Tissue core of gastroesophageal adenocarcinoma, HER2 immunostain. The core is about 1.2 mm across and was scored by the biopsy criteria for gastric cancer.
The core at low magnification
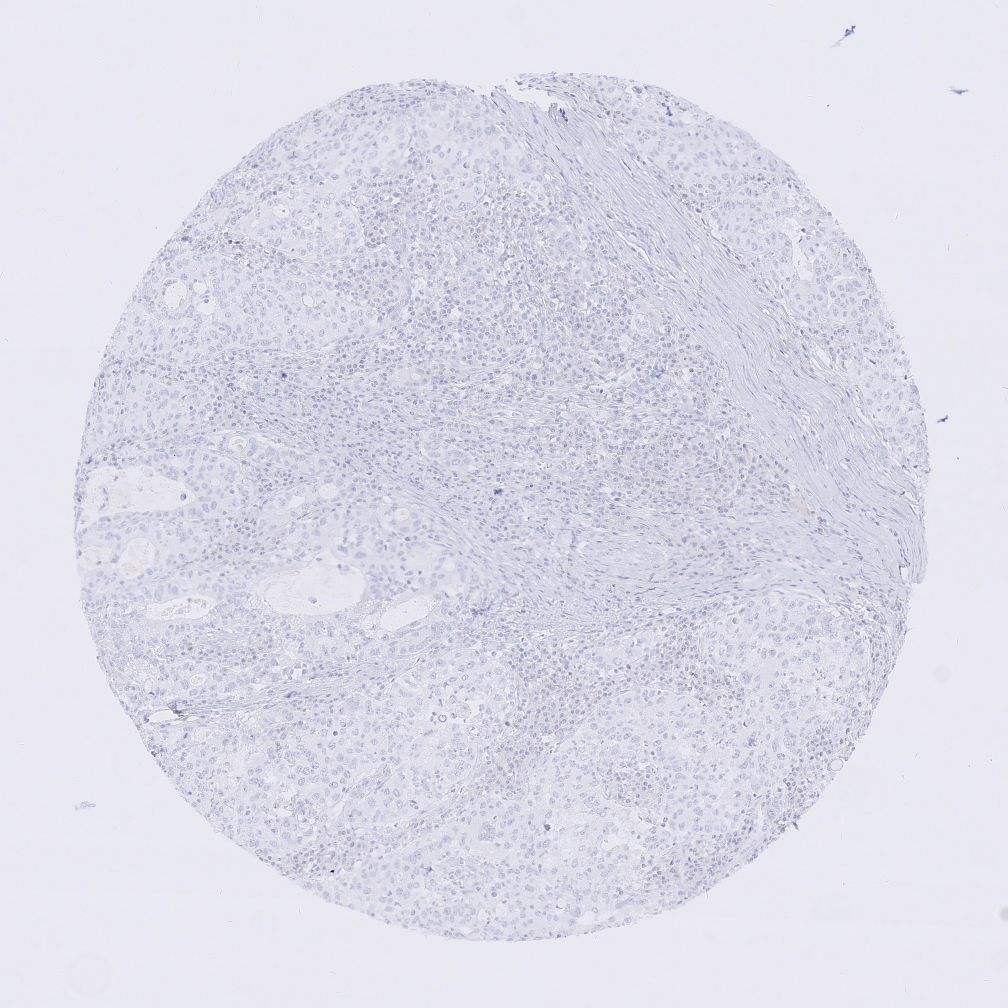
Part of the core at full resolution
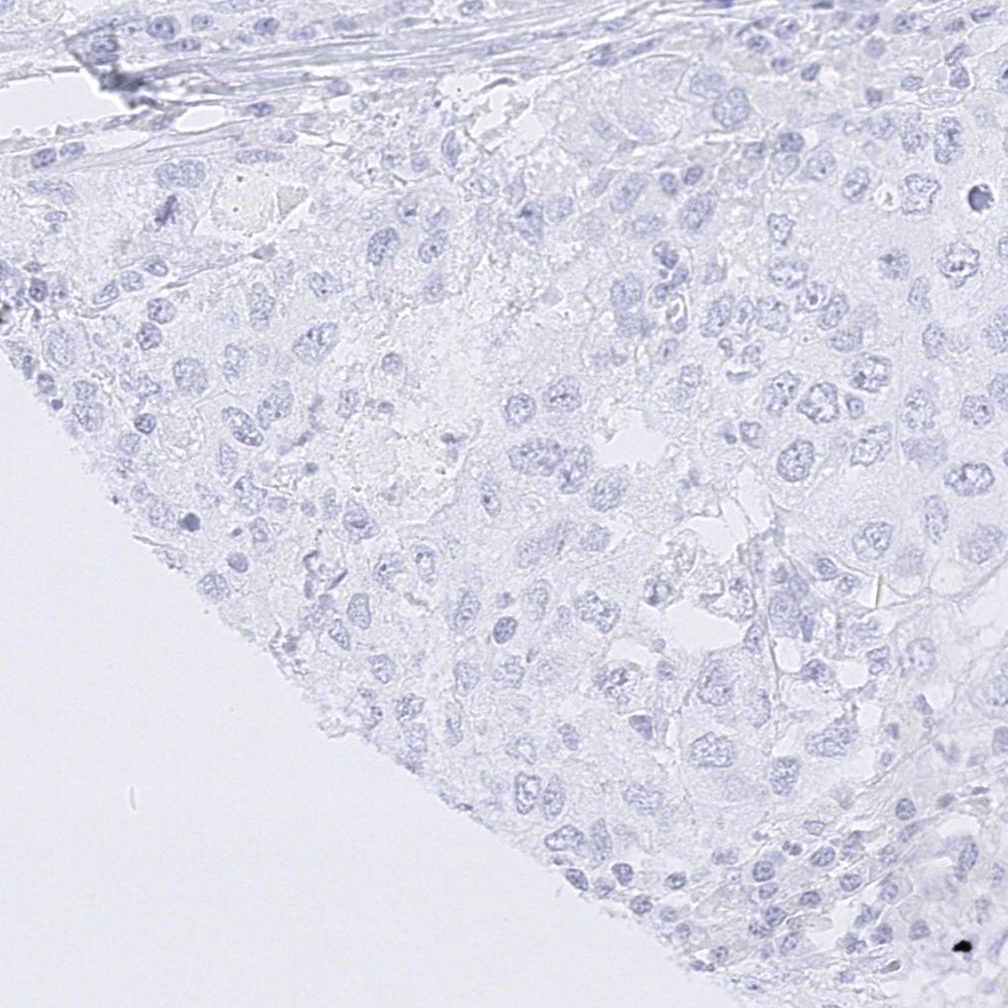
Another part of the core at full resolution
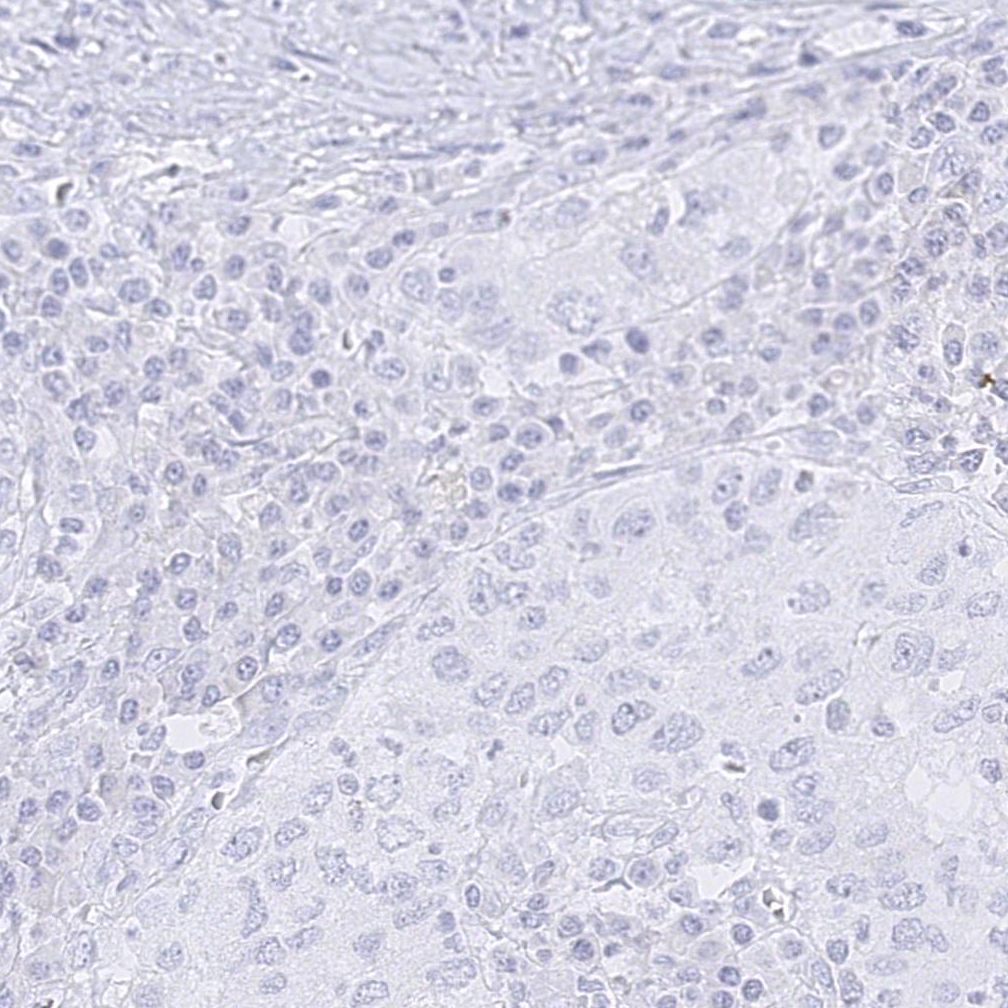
HER2 score: 0
Interpretation: negative